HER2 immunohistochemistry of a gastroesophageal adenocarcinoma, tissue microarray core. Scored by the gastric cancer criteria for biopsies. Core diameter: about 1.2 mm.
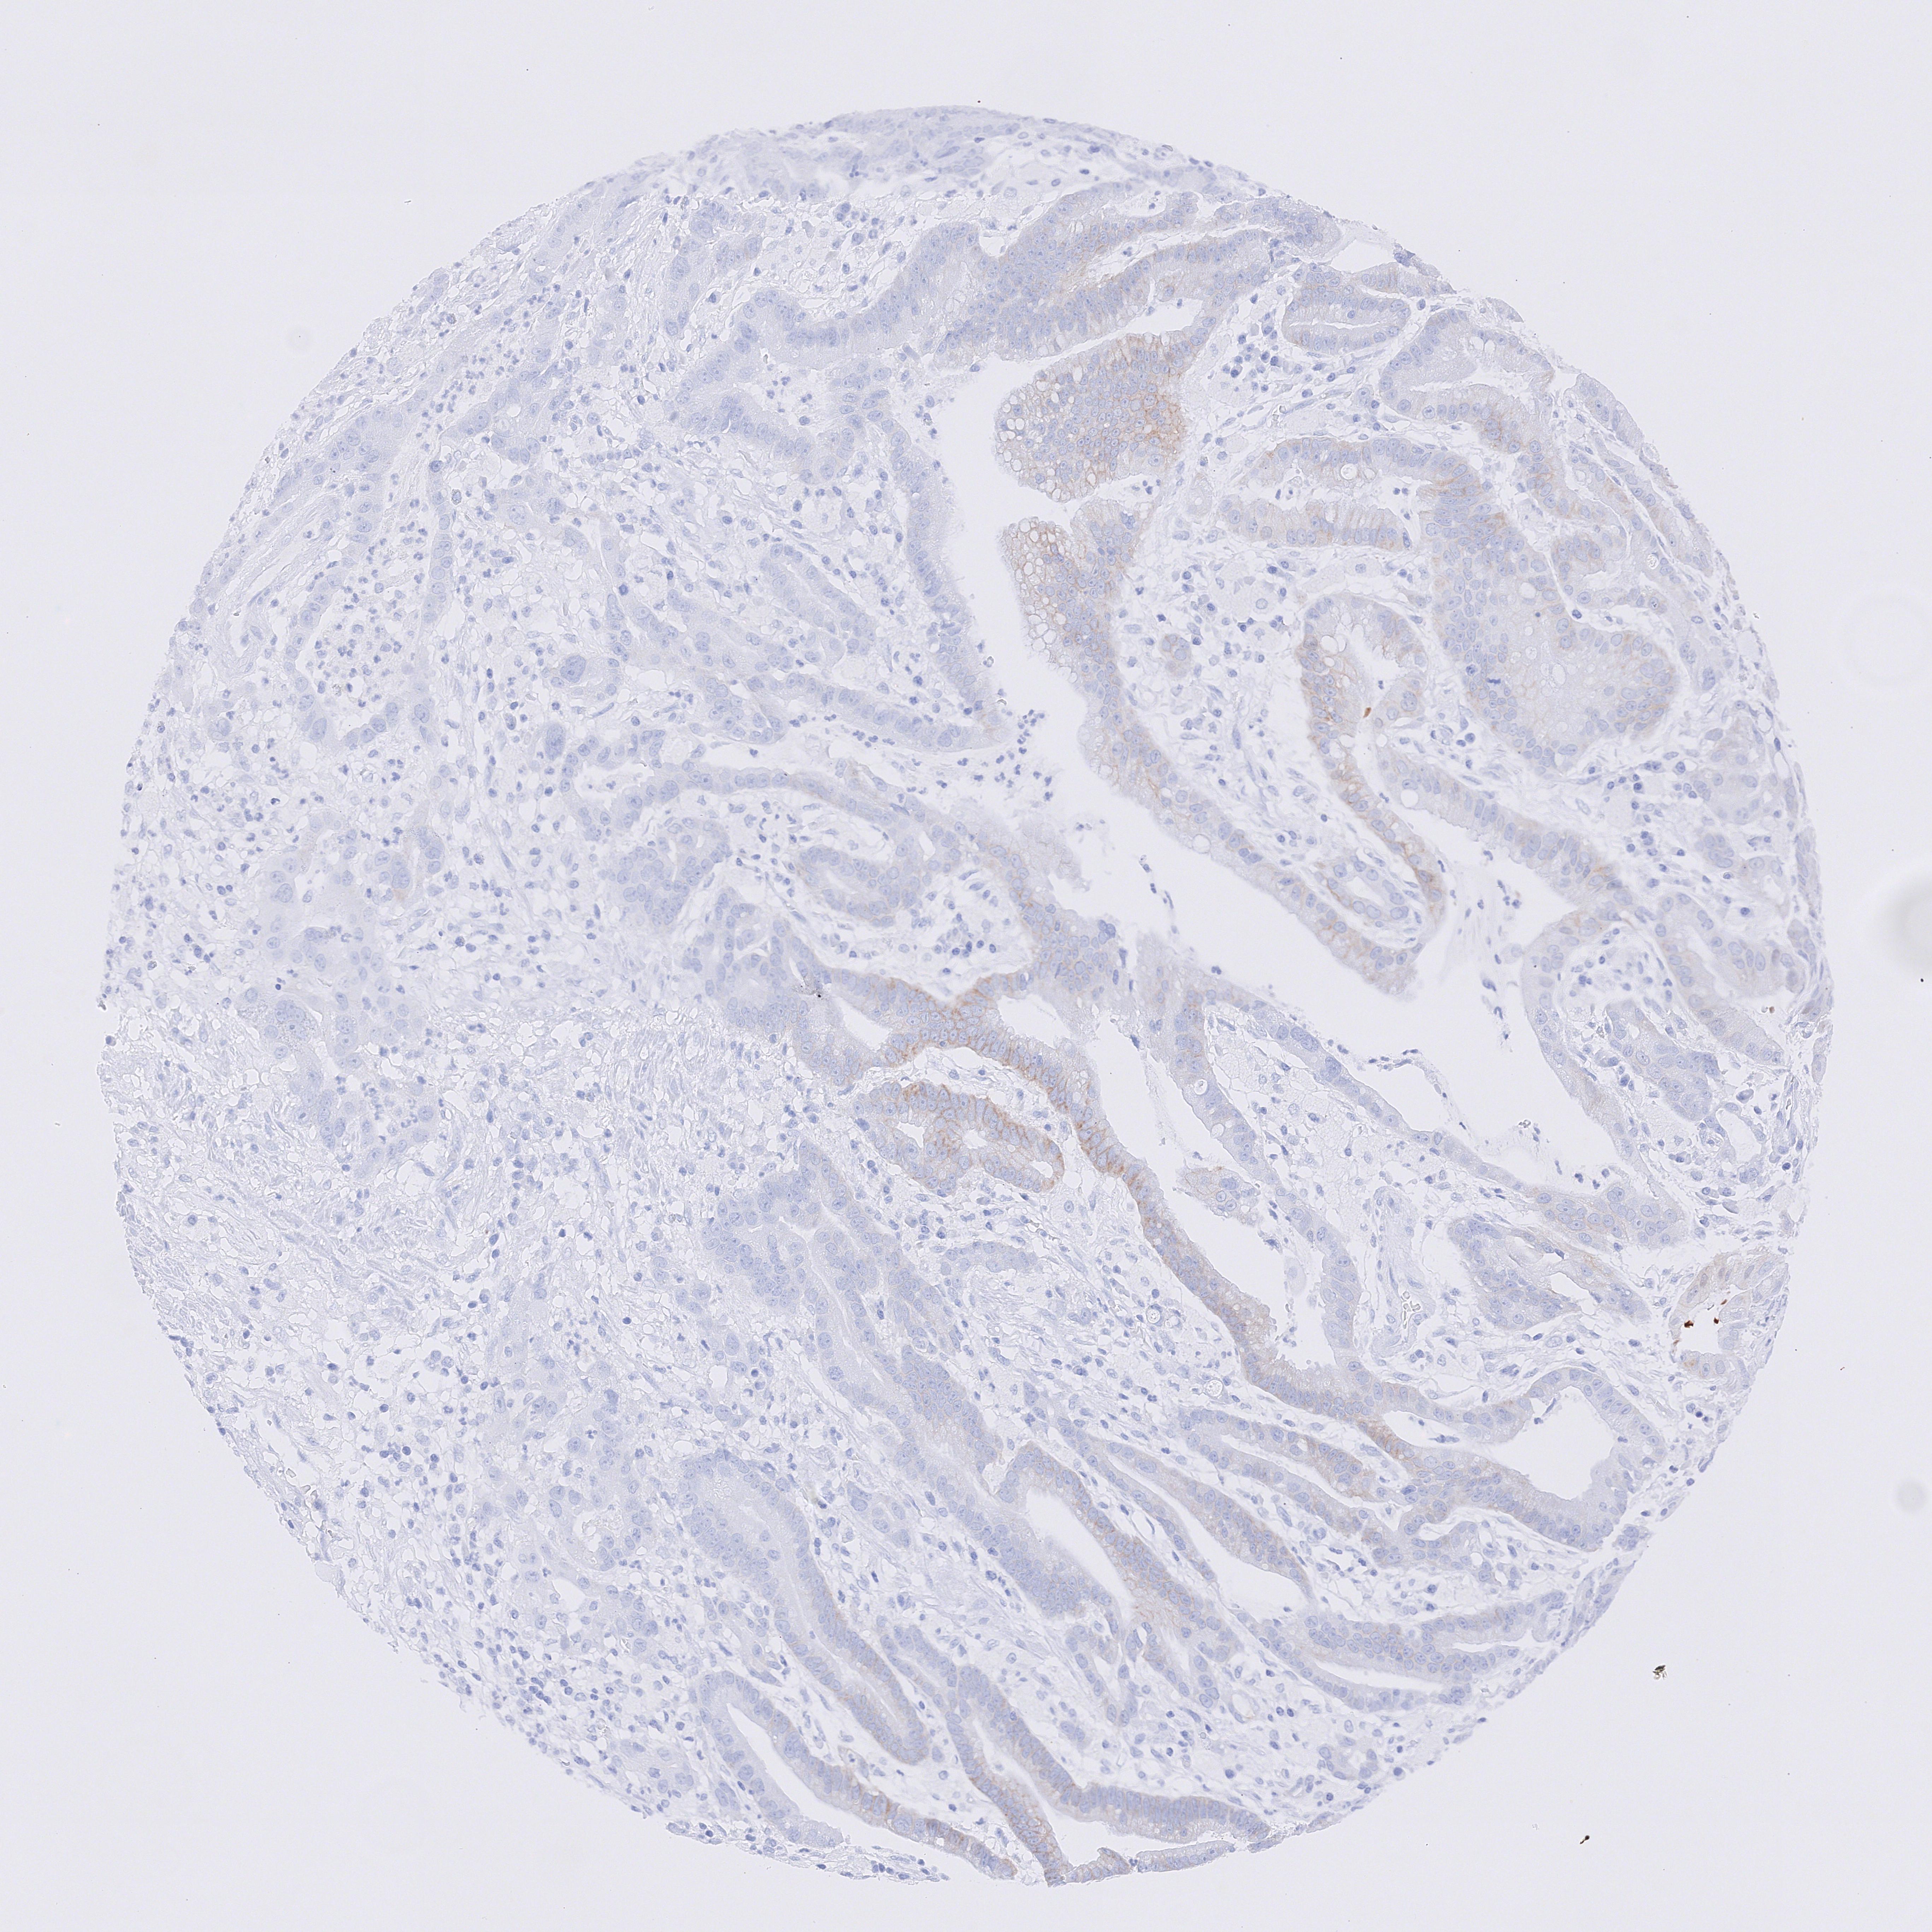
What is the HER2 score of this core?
Score 2+, which is equivocal.
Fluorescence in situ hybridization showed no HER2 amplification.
Final HER2 status: negative.